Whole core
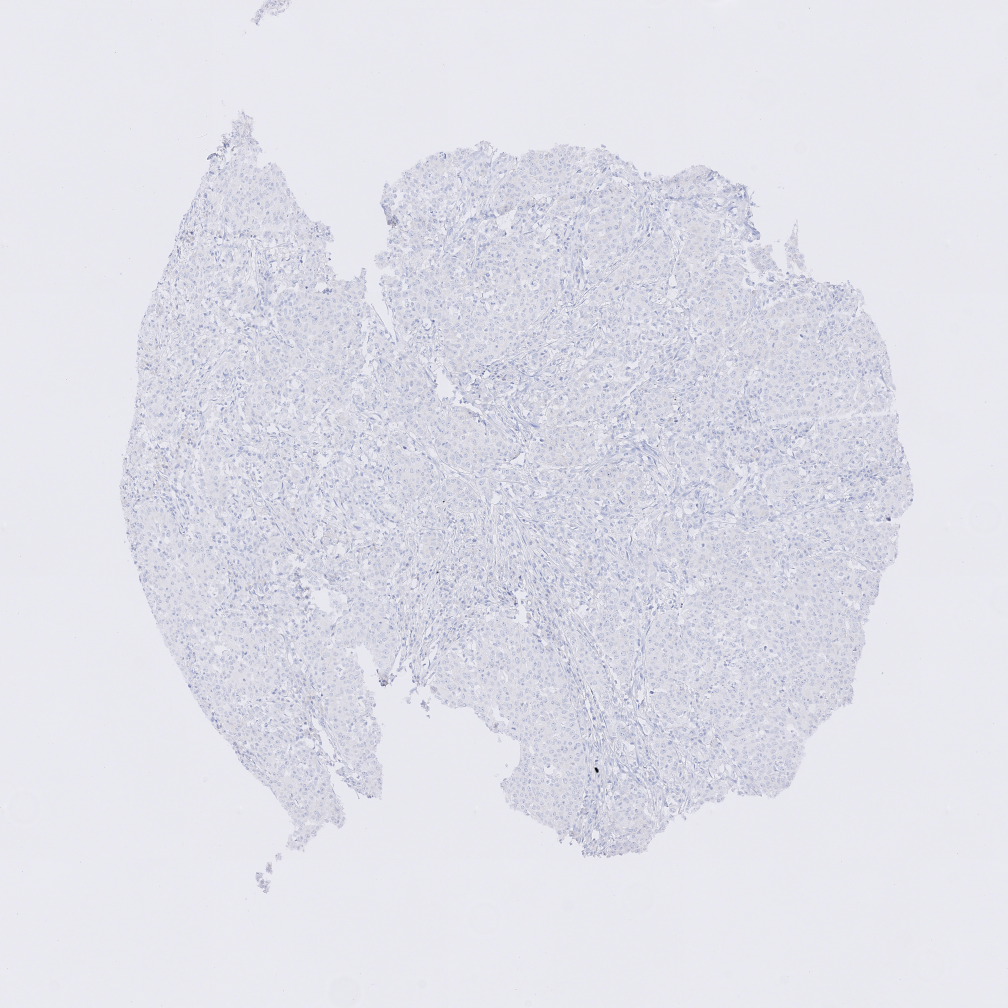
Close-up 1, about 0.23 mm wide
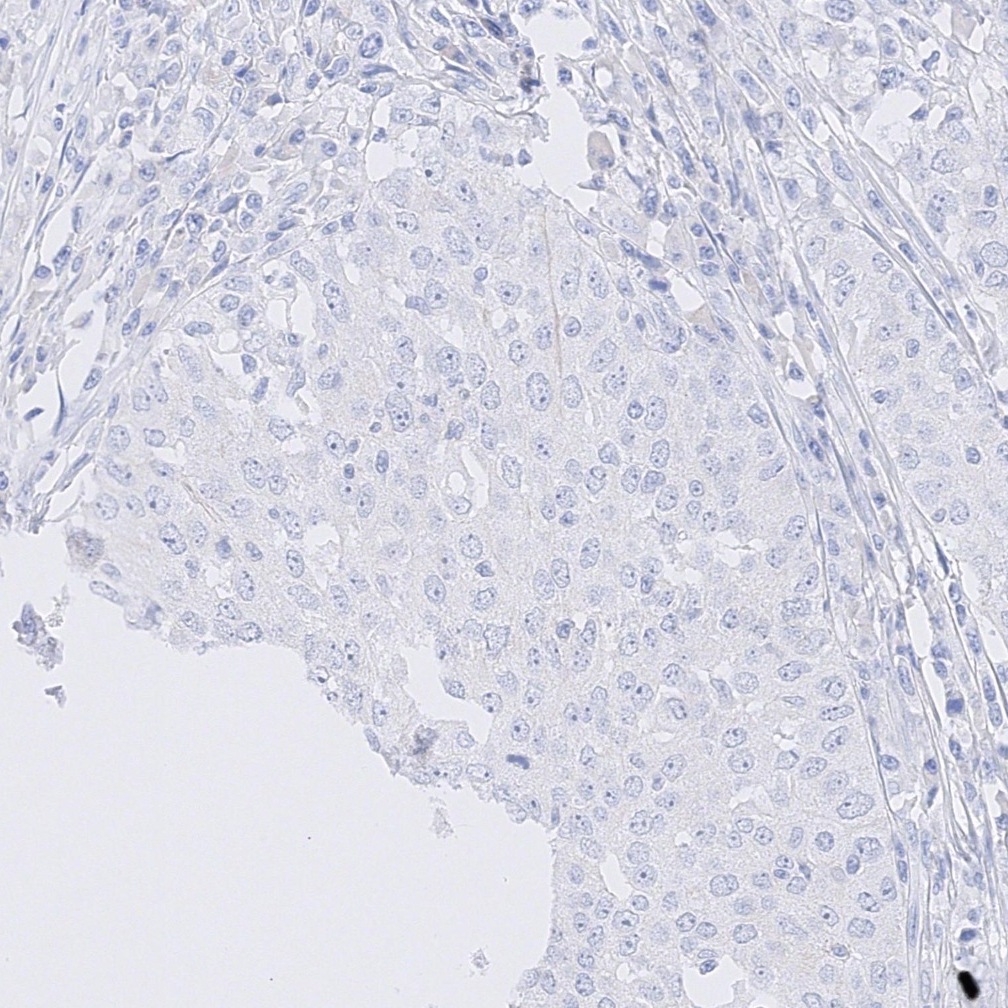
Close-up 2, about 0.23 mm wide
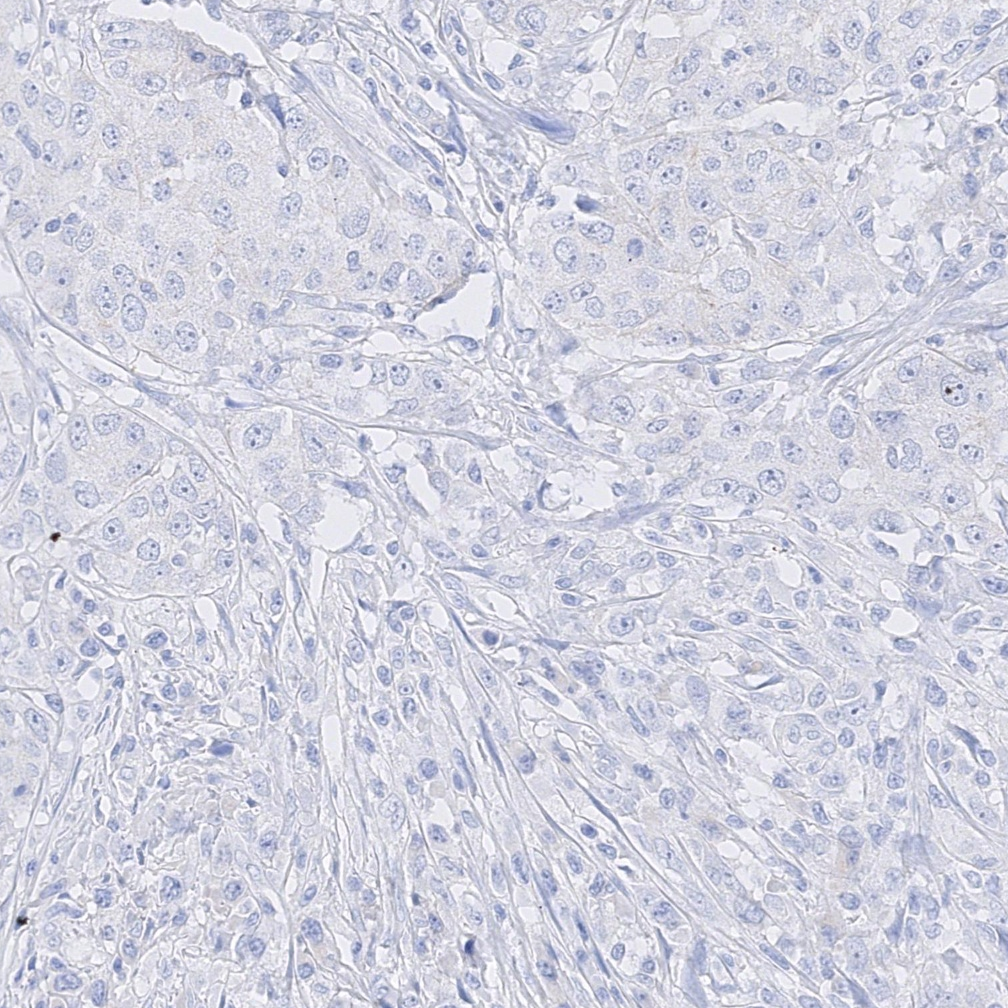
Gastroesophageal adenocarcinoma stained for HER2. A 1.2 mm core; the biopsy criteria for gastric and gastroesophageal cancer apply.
{"her2_status": "negative"}